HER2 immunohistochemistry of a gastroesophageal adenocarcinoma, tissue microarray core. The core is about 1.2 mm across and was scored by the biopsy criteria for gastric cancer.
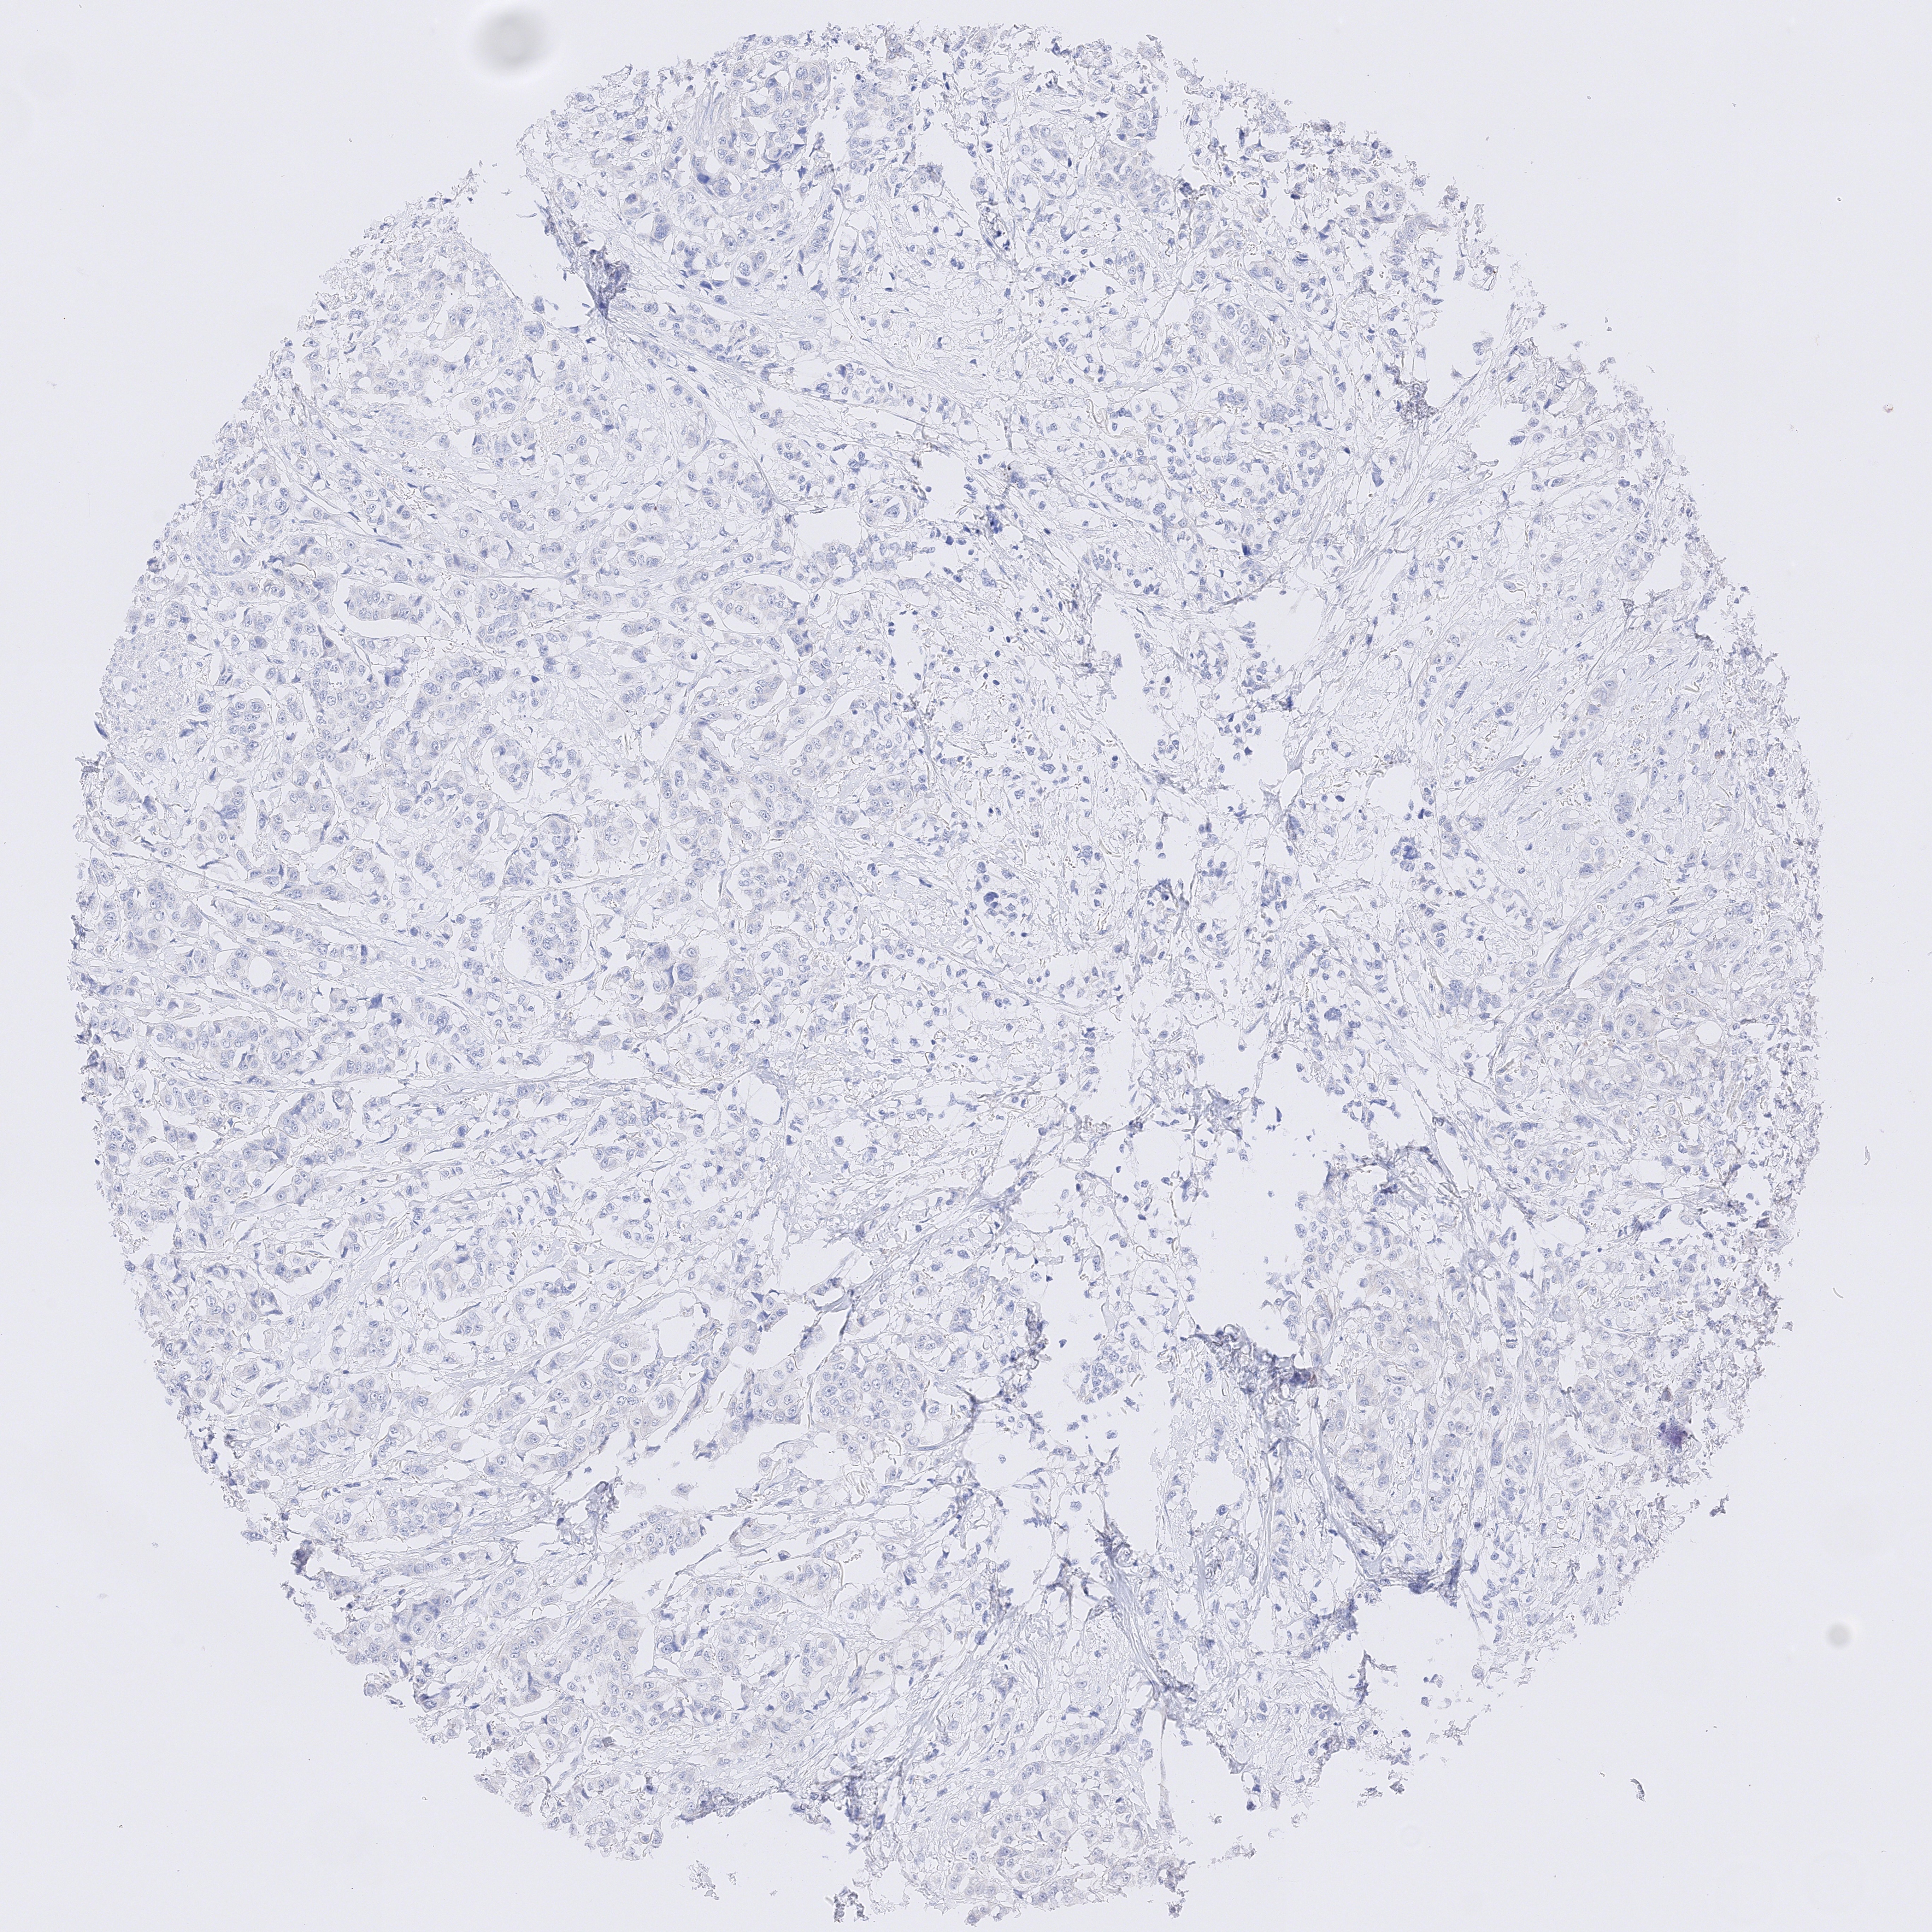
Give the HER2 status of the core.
This core's HER2 status is negative.